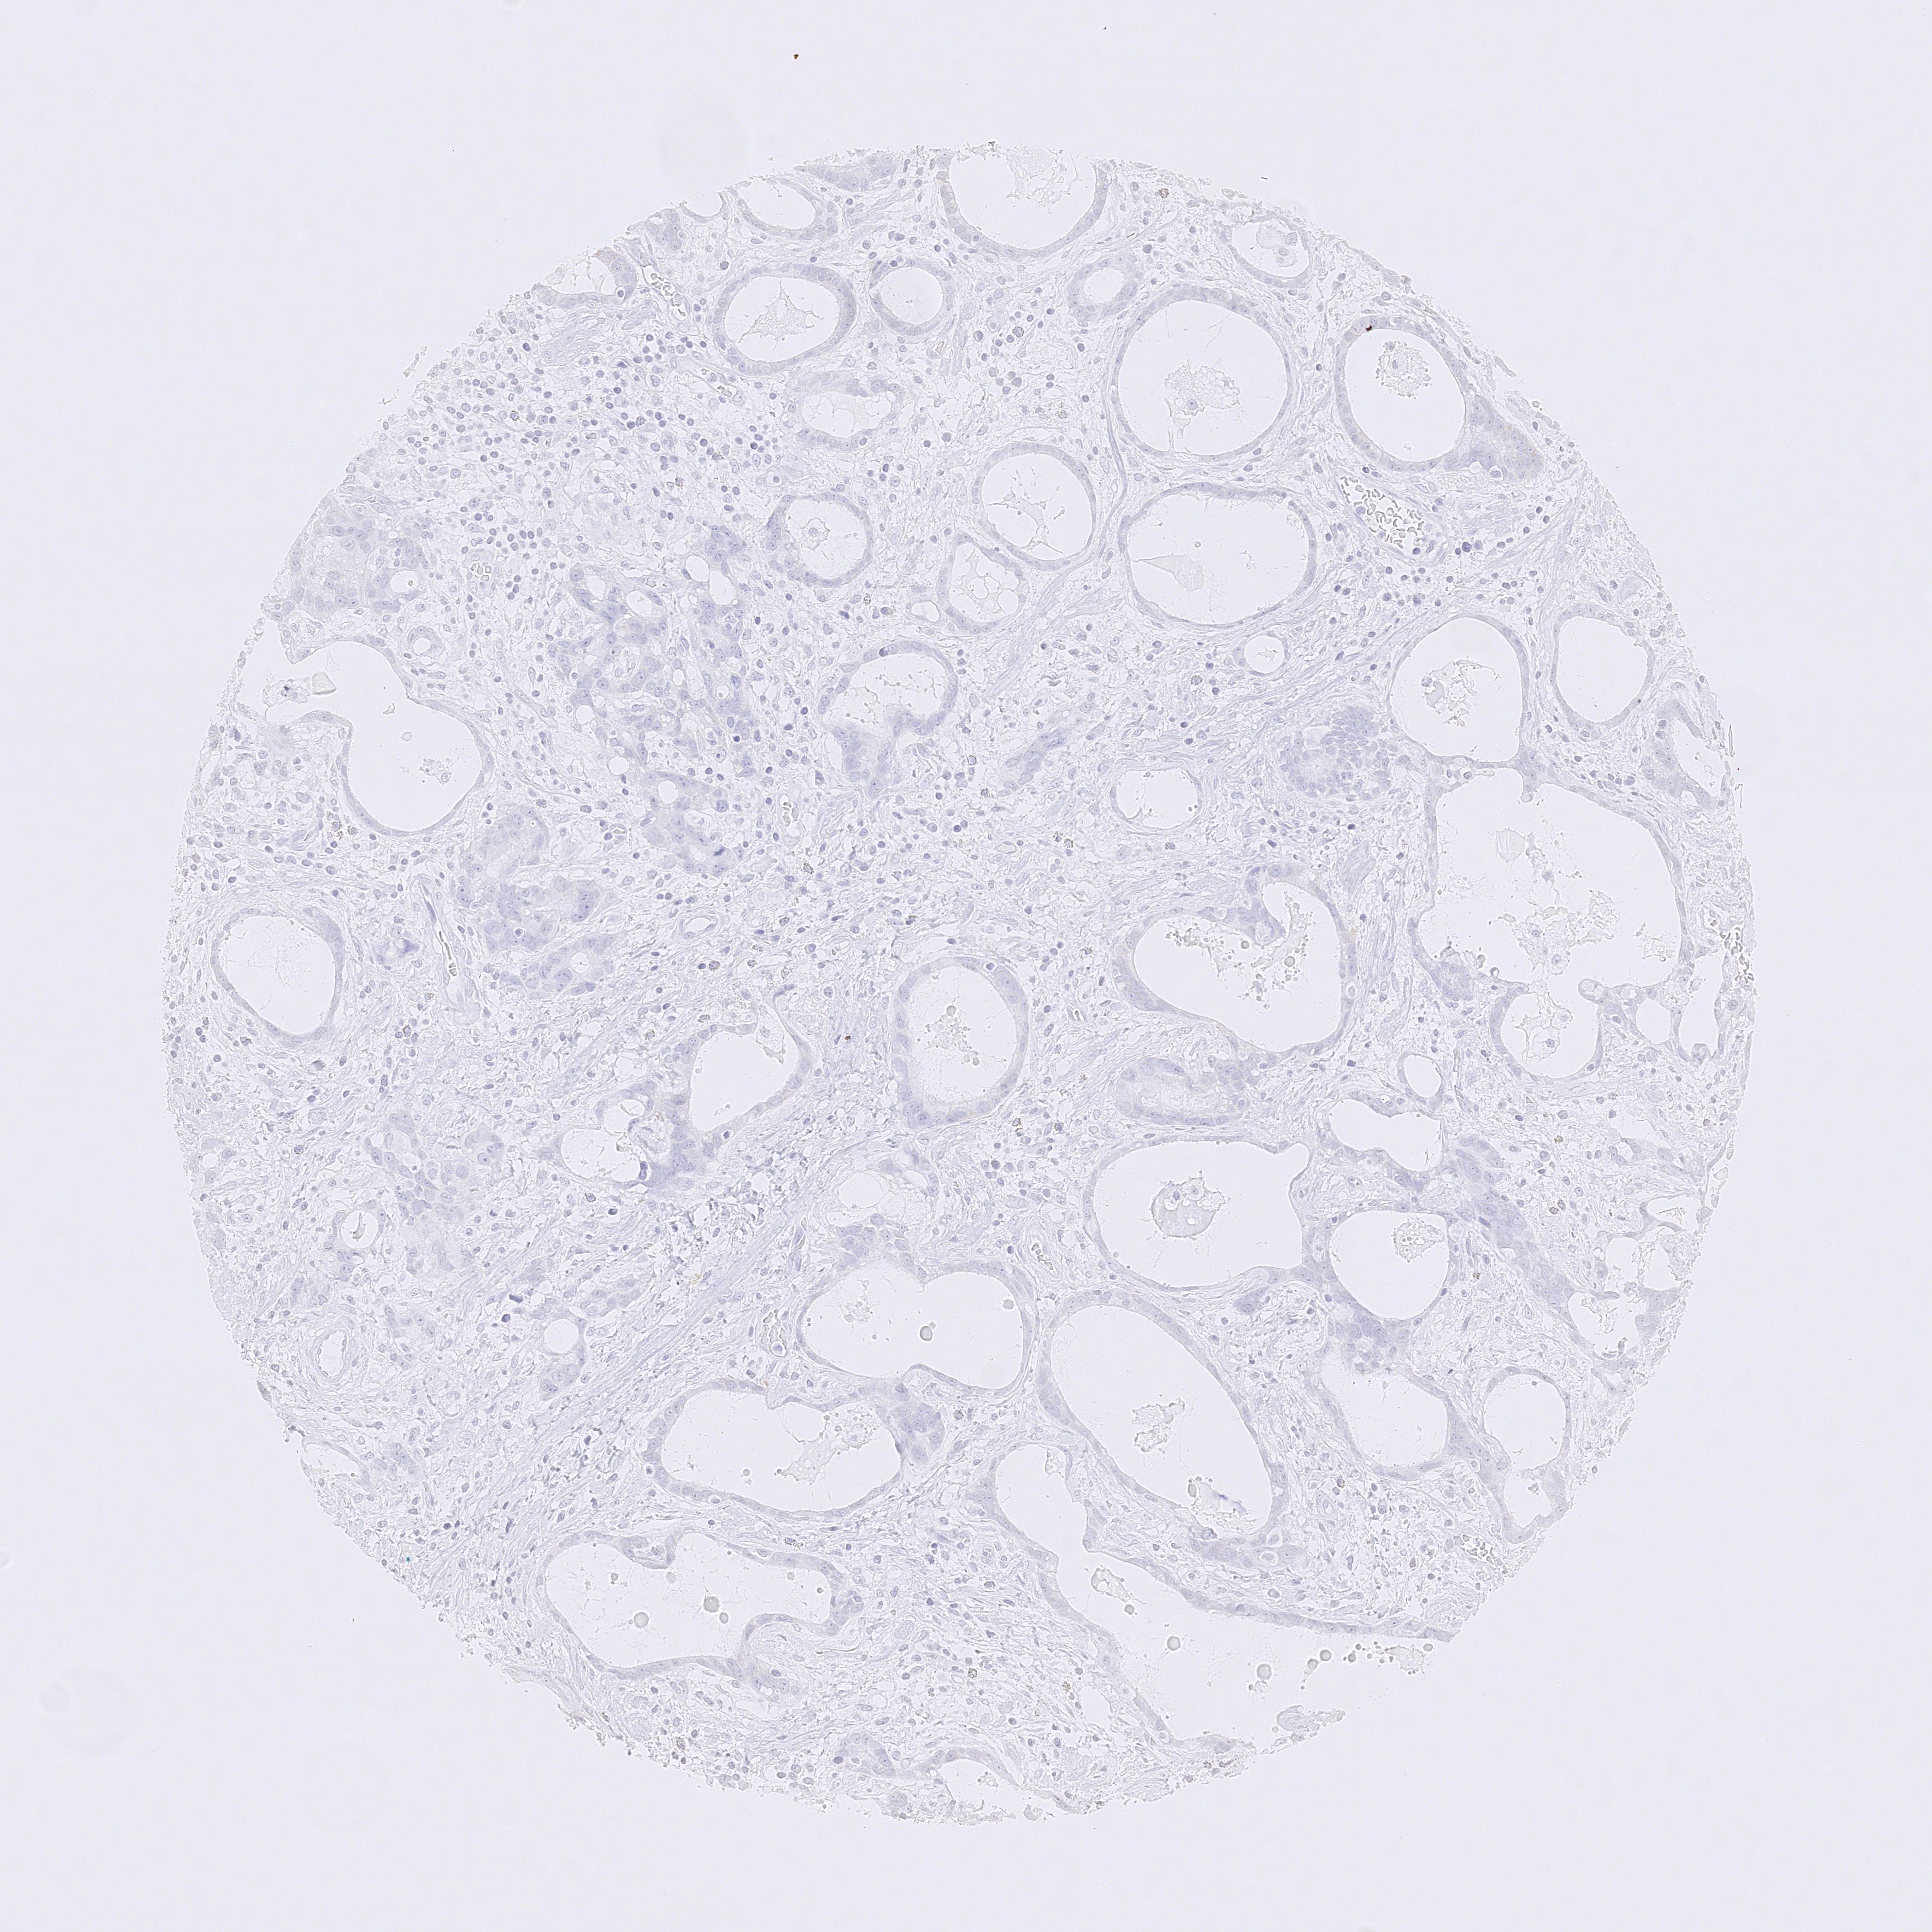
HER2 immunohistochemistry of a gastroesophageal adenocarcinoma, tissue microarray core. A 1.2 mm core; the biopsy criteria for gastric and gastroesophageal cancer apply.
HER2 IHC score 0, defined as no group of 5 or more tumor cells with membrane staining. The result is negative.